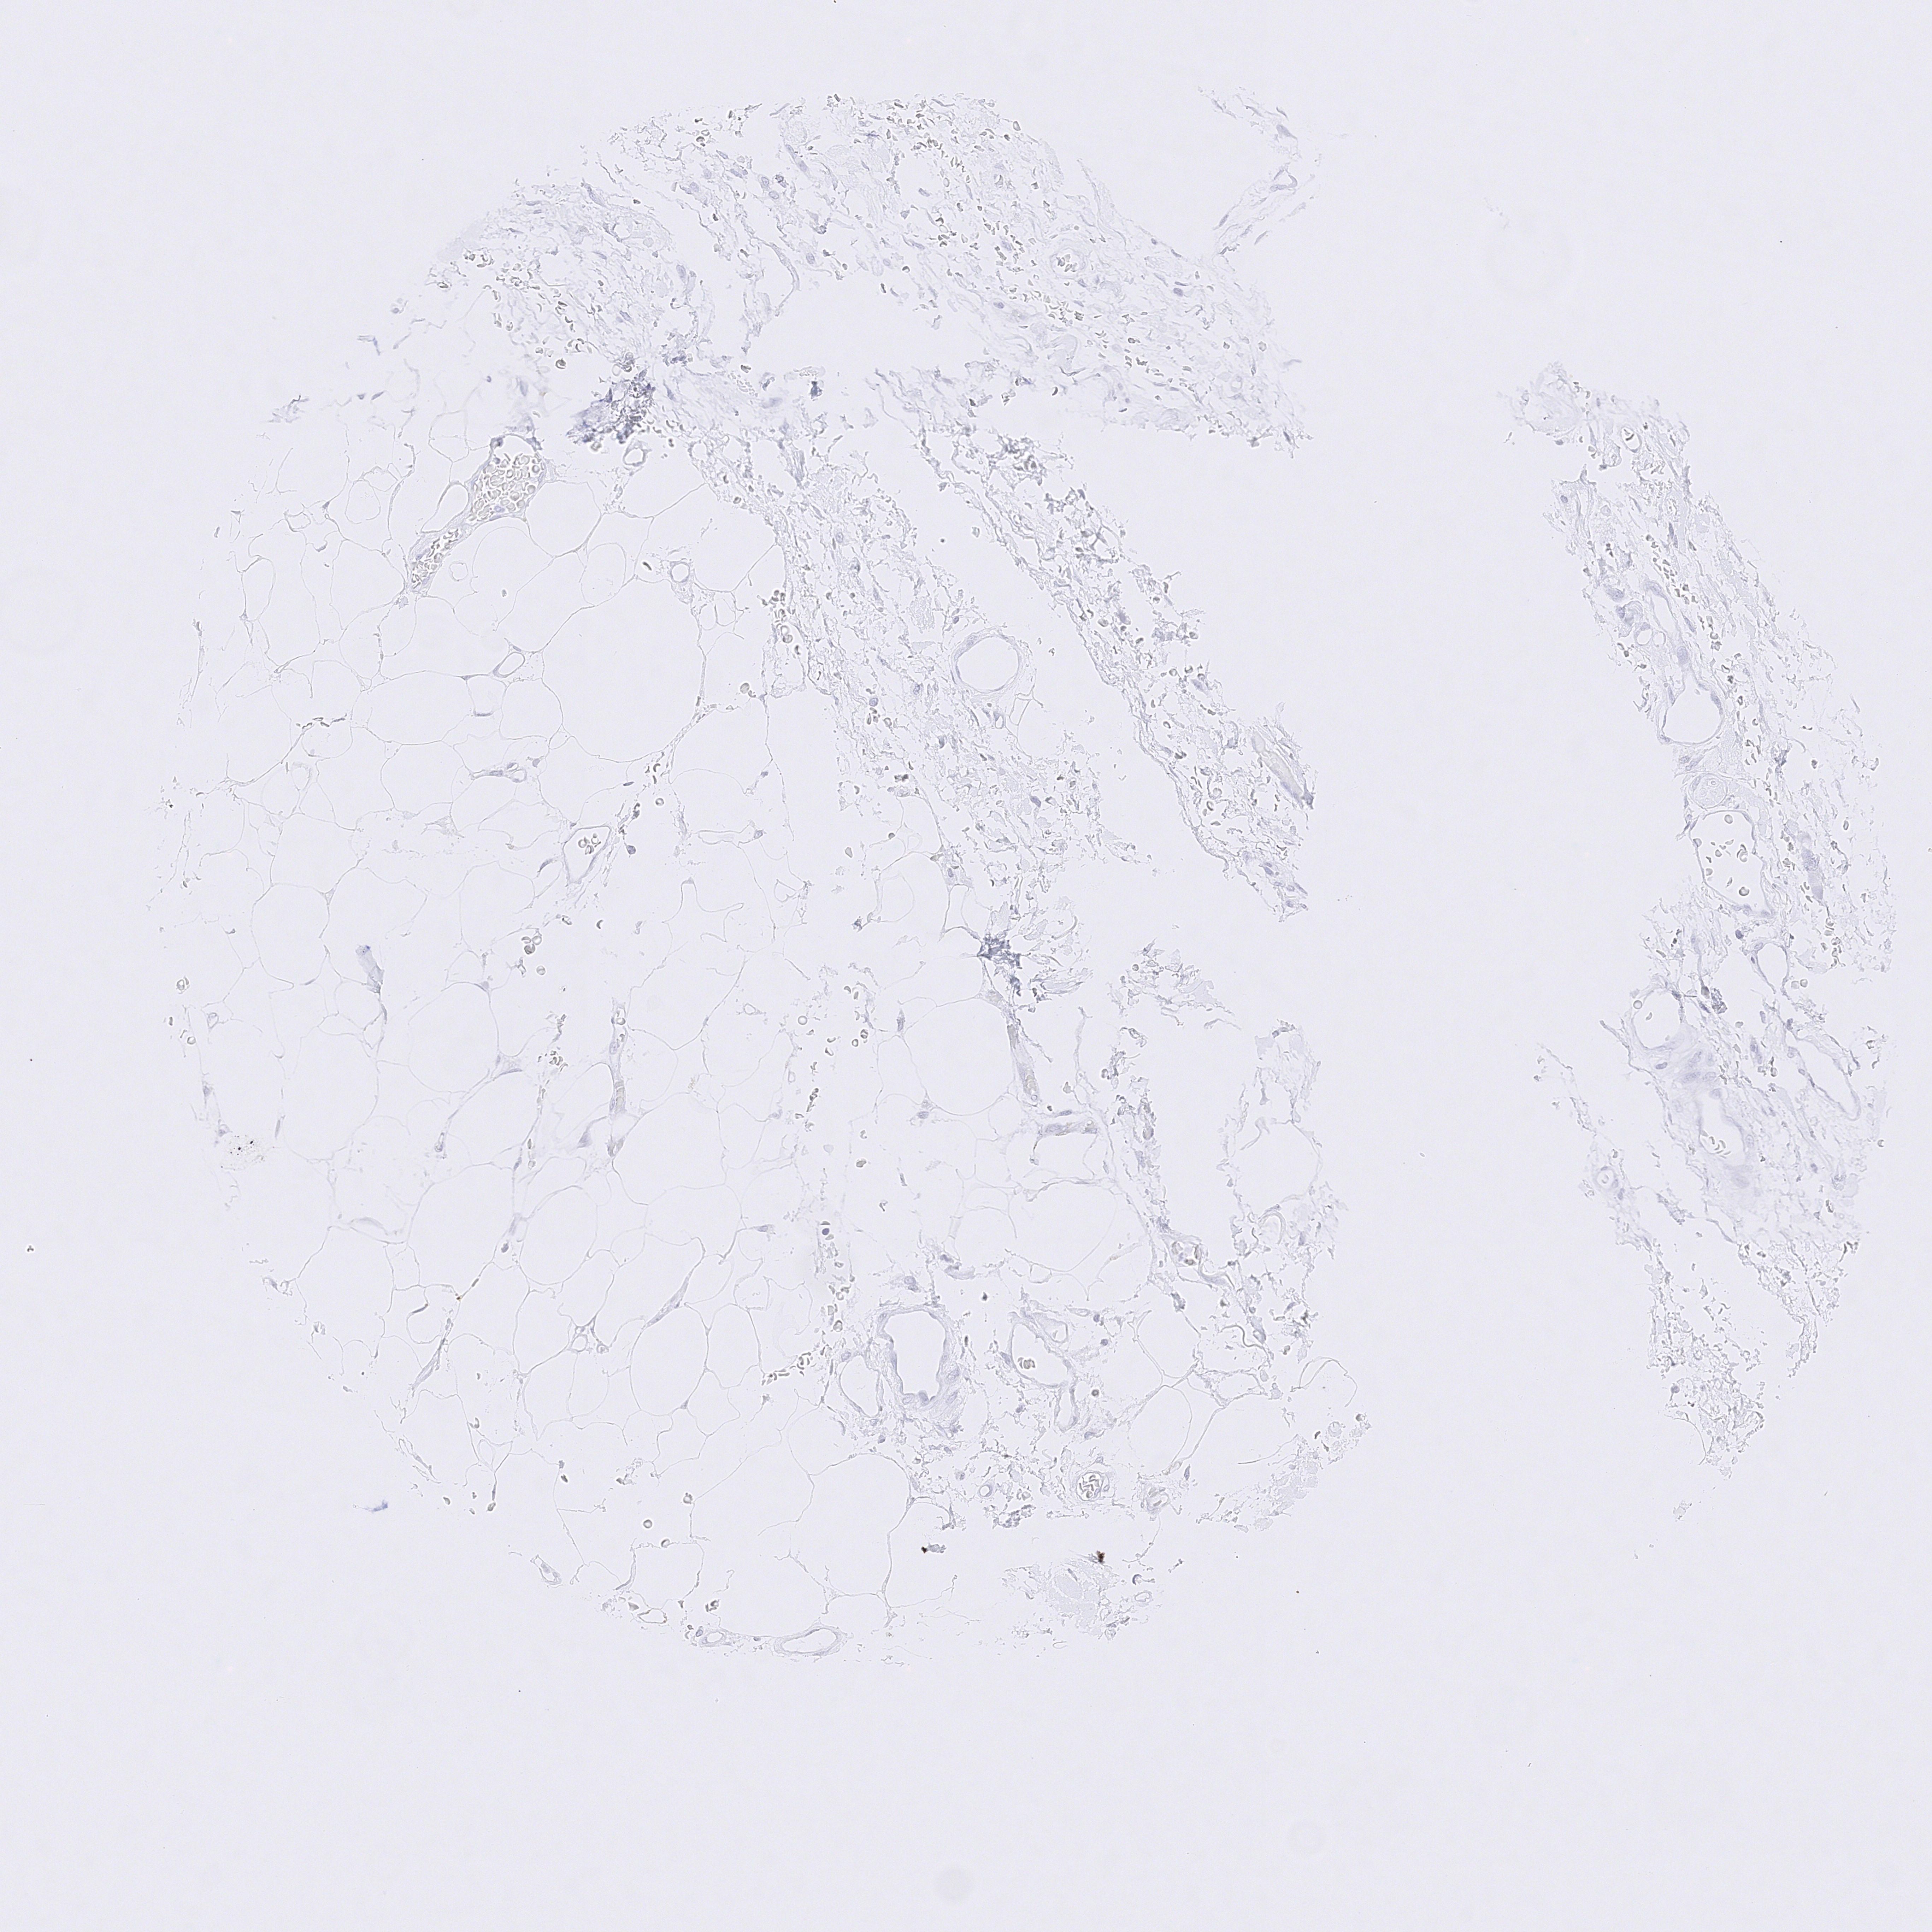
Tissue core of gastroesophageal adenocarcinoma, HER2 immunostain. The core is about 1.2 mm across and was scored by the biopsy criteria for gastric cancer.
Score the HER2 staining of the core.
Negative for HER2 by immunohistochemistry (score 0).